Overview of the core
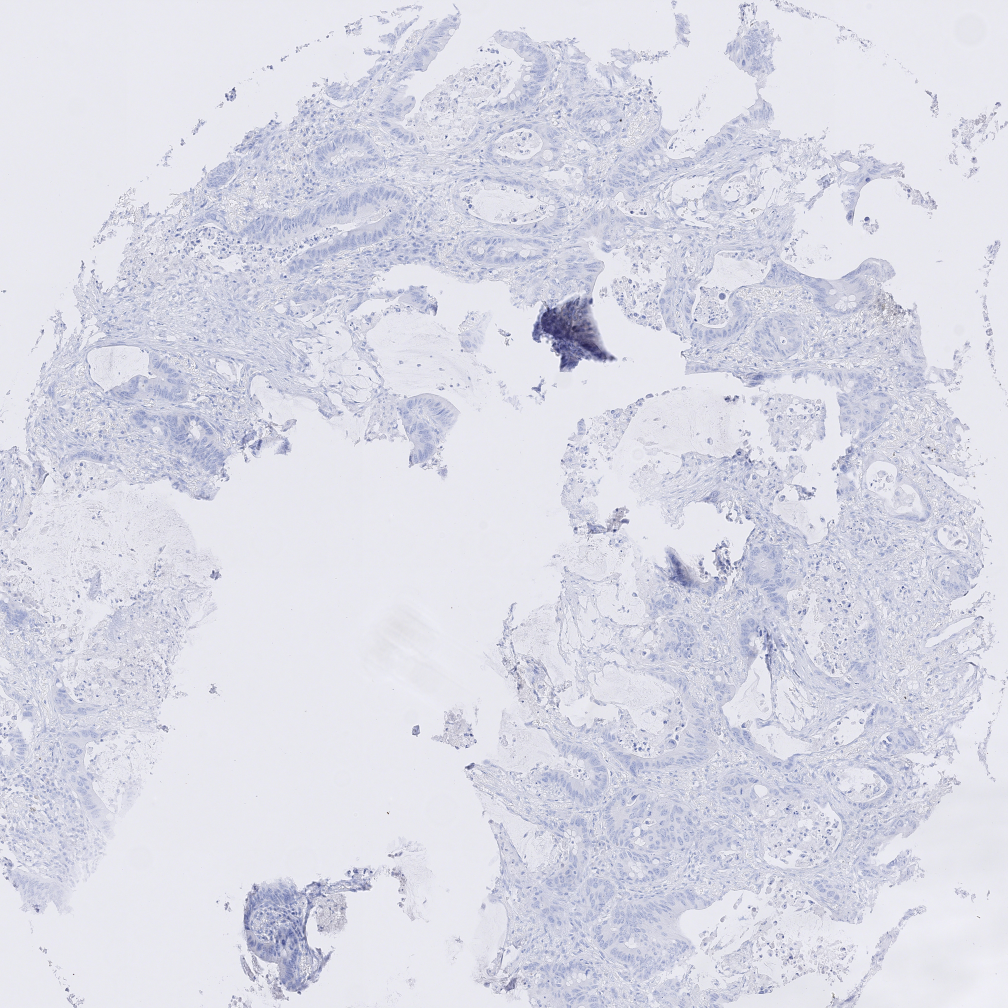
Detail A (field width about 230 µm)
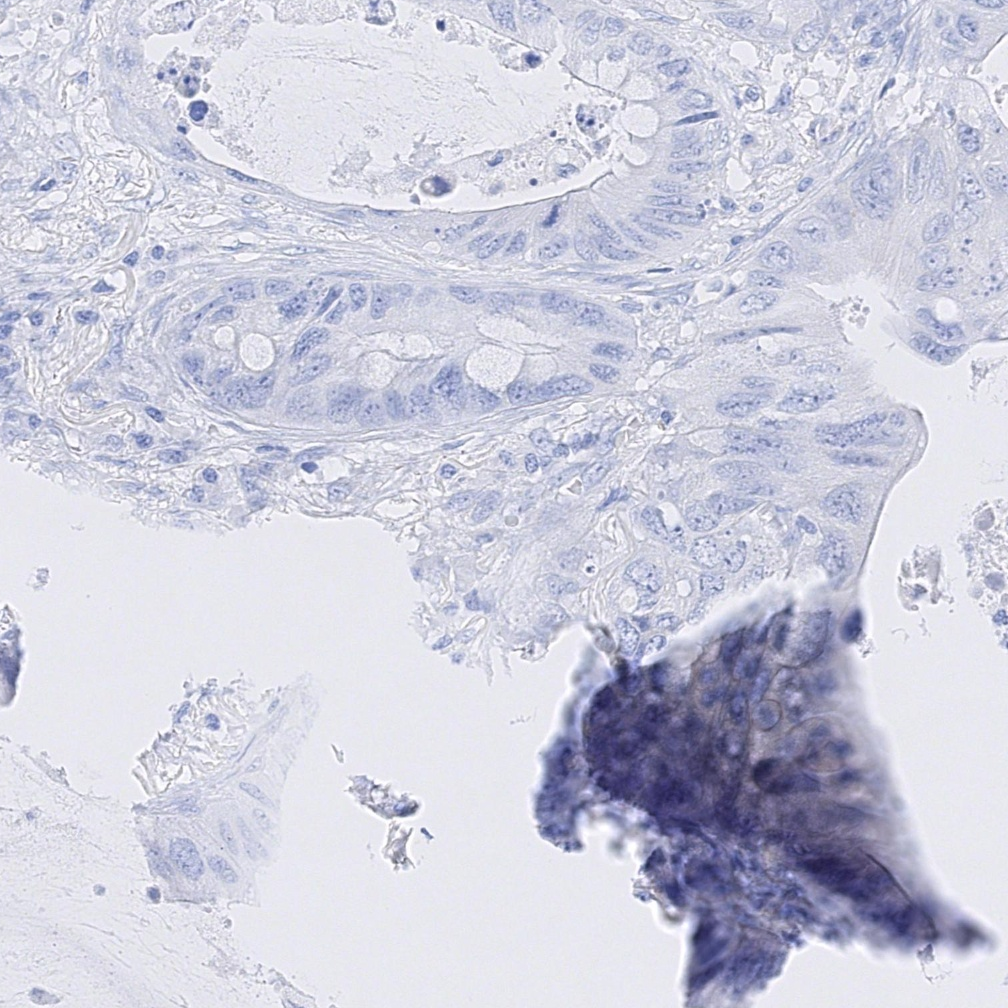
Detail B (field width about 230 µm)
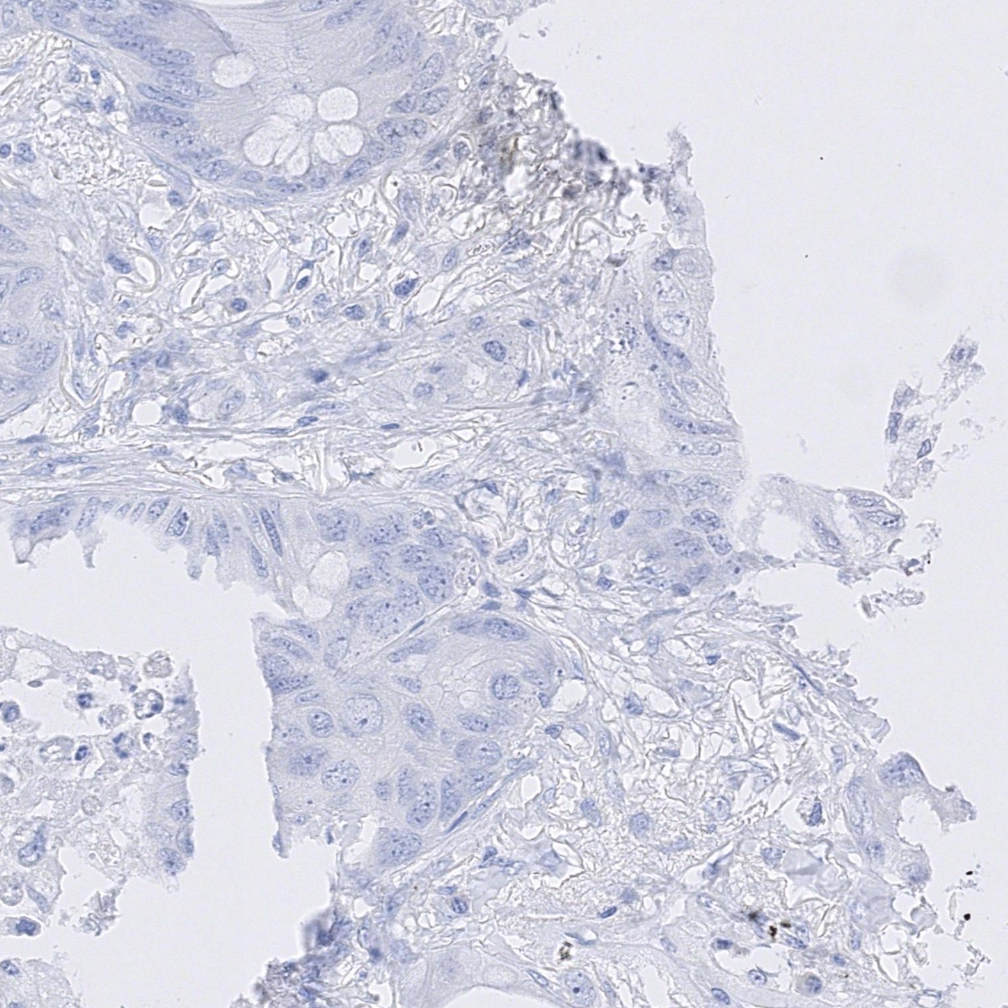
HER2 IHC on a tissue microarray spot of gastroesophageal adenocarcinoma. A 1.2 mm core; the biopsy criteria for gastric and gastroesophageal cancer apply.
HER2 status: negative